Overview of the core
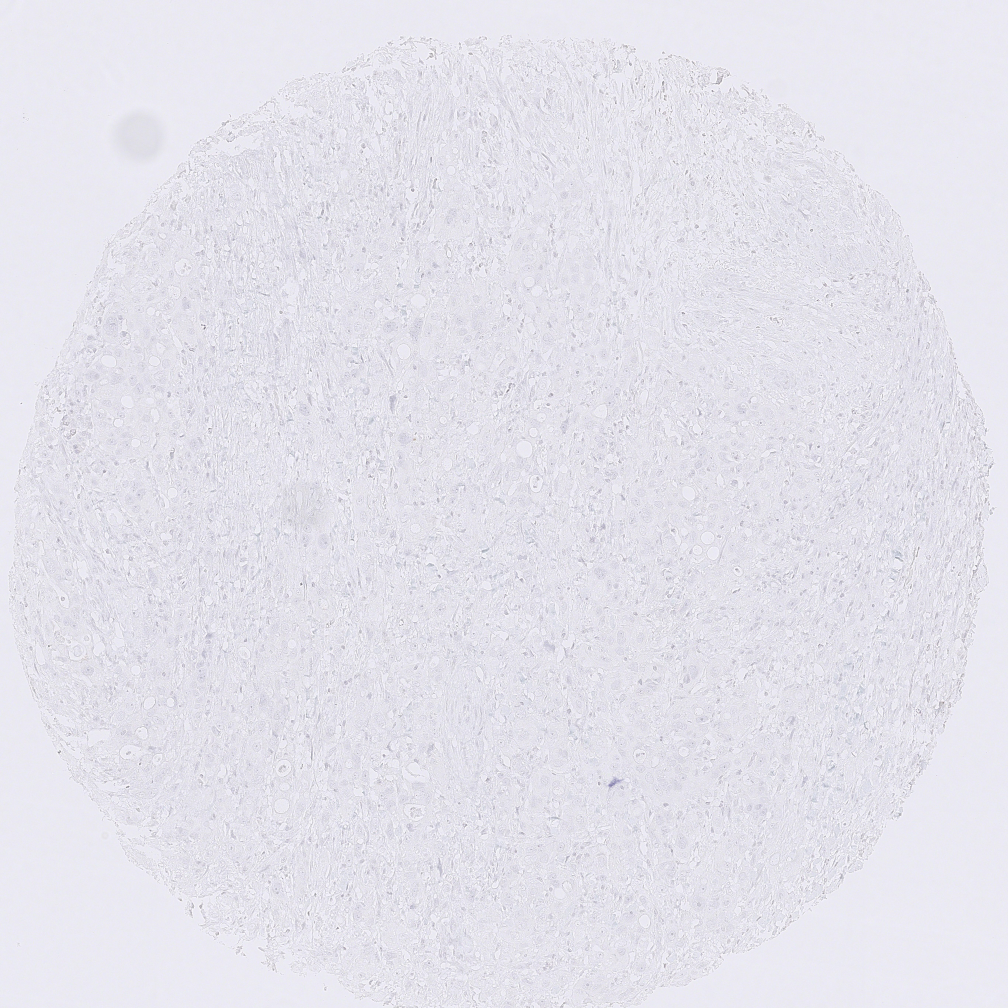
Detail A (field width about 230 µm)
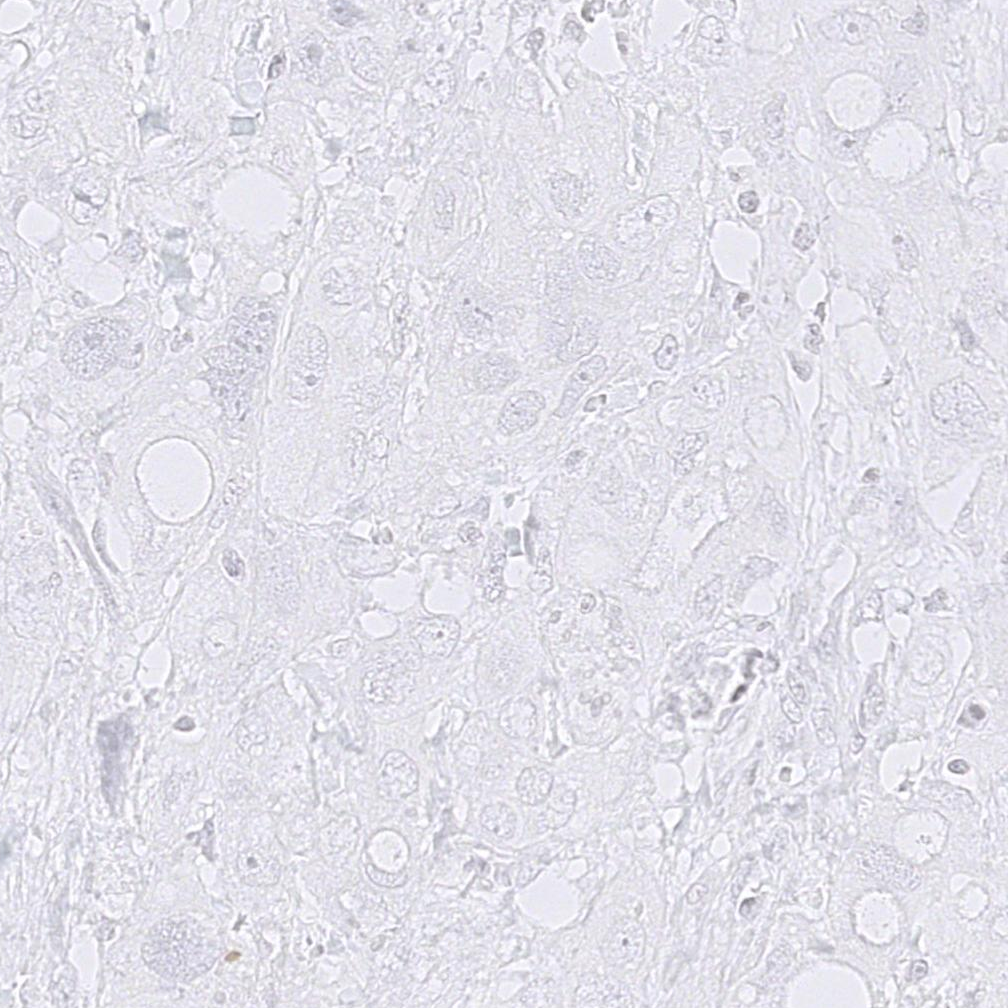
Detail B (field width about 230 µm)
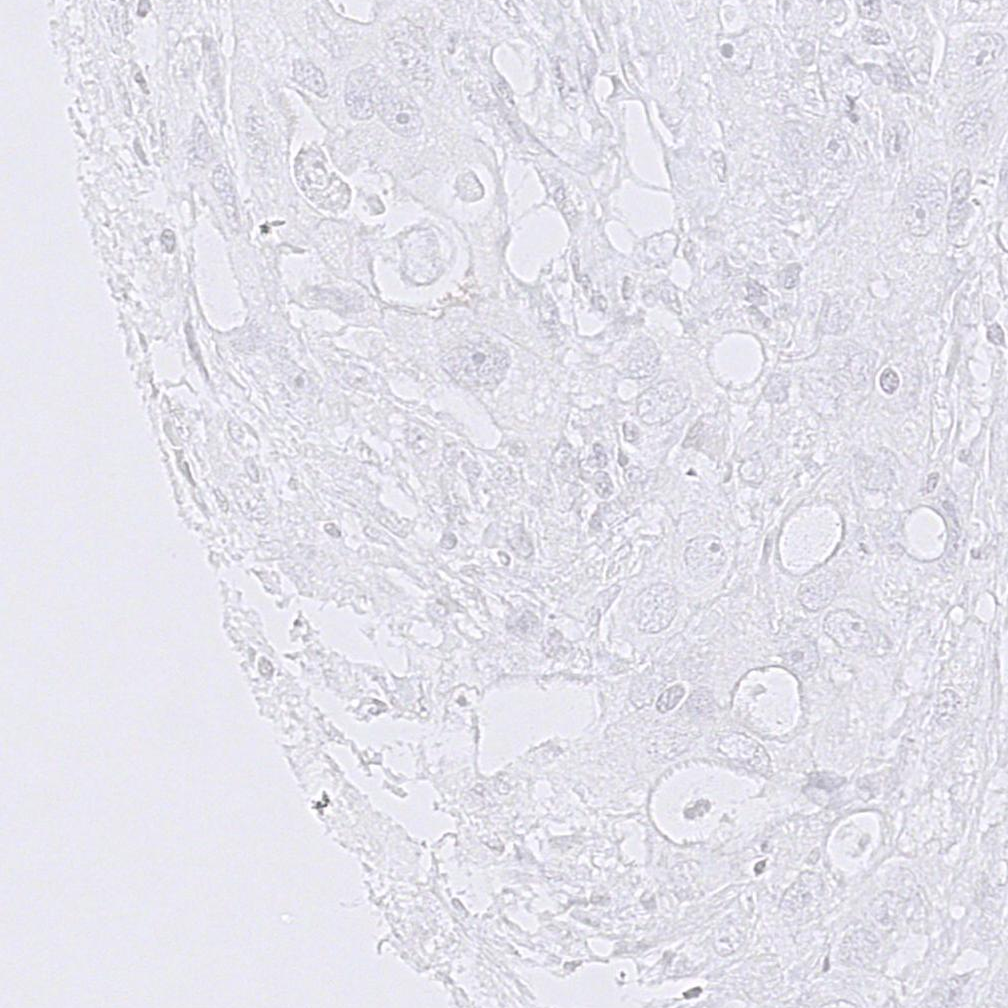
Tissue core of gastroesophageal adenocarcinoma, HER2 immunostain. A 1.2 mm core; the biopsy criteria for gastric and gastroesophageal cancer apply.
HER2 IHC score: 0
Interpretation: negative